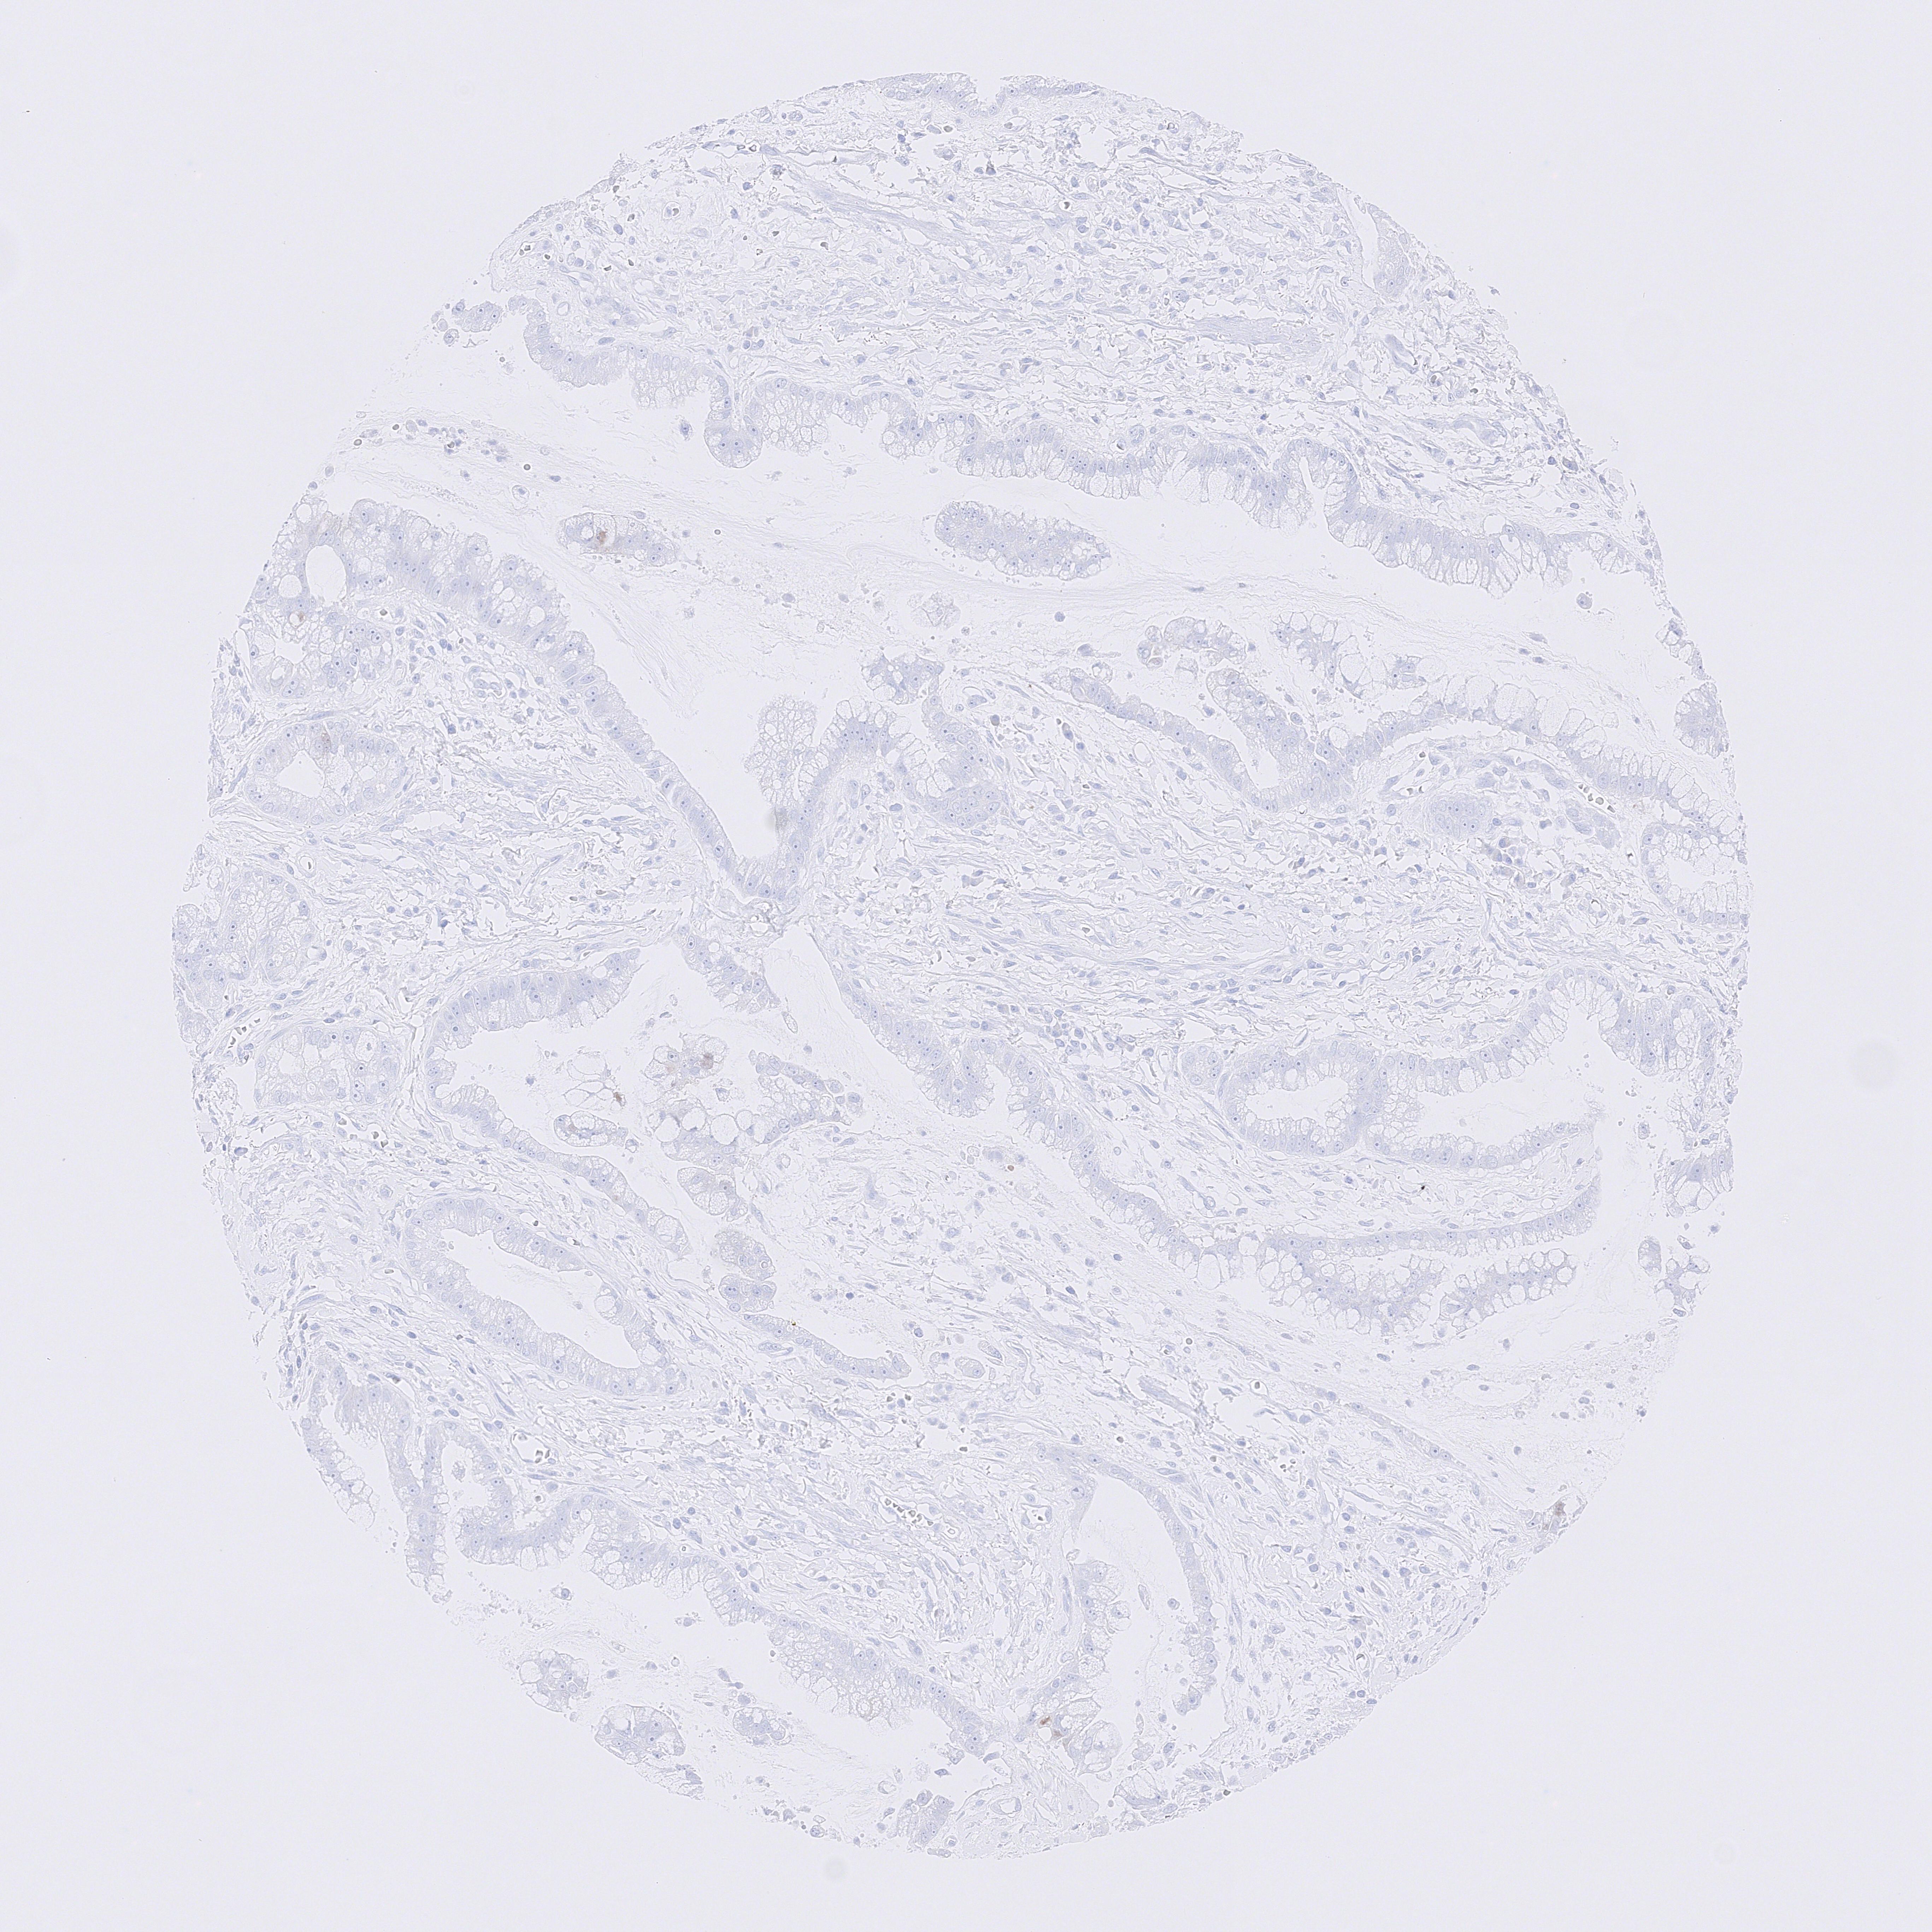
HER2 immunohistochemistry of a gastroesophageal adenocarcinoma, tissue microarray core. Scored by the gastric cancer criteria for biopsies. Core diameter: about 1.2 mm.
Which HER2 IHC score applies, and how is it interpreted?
HER2 score 0, defined as no membrane staining, or staining in fewer than 5 tumor cells. The result is negative.